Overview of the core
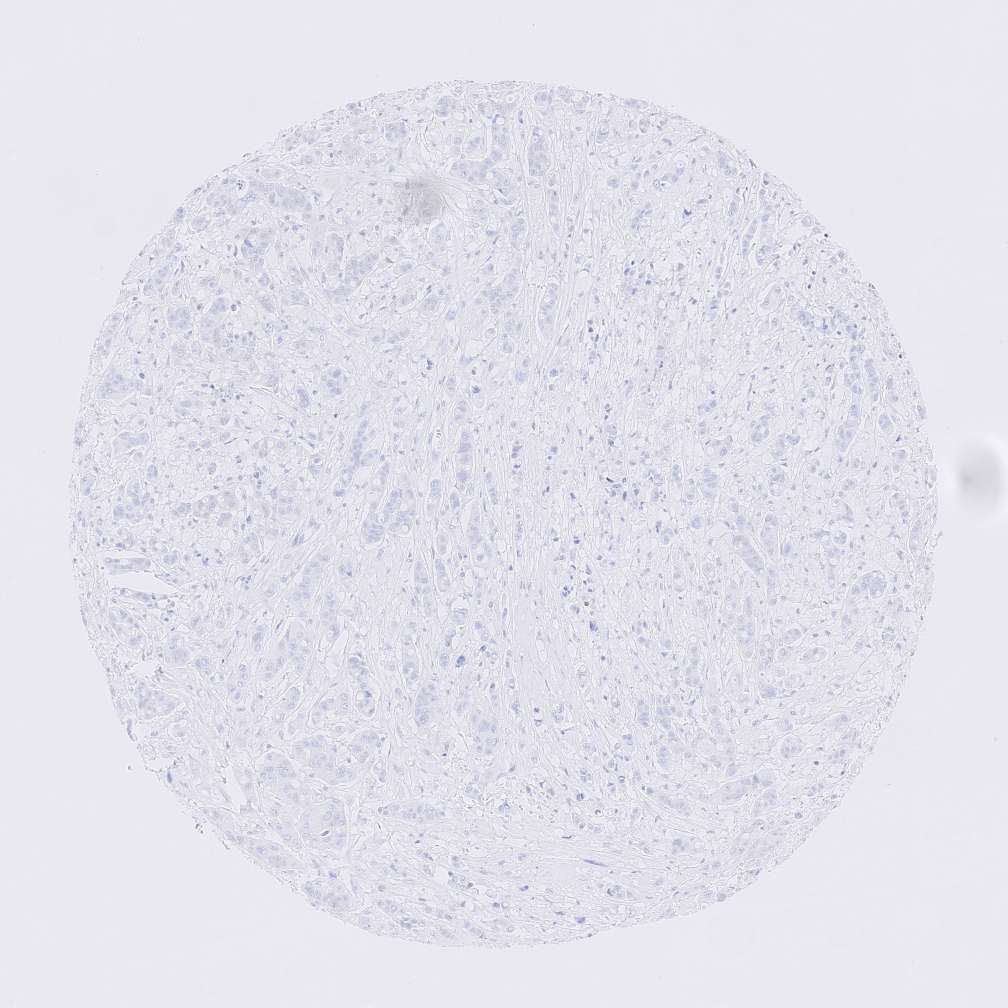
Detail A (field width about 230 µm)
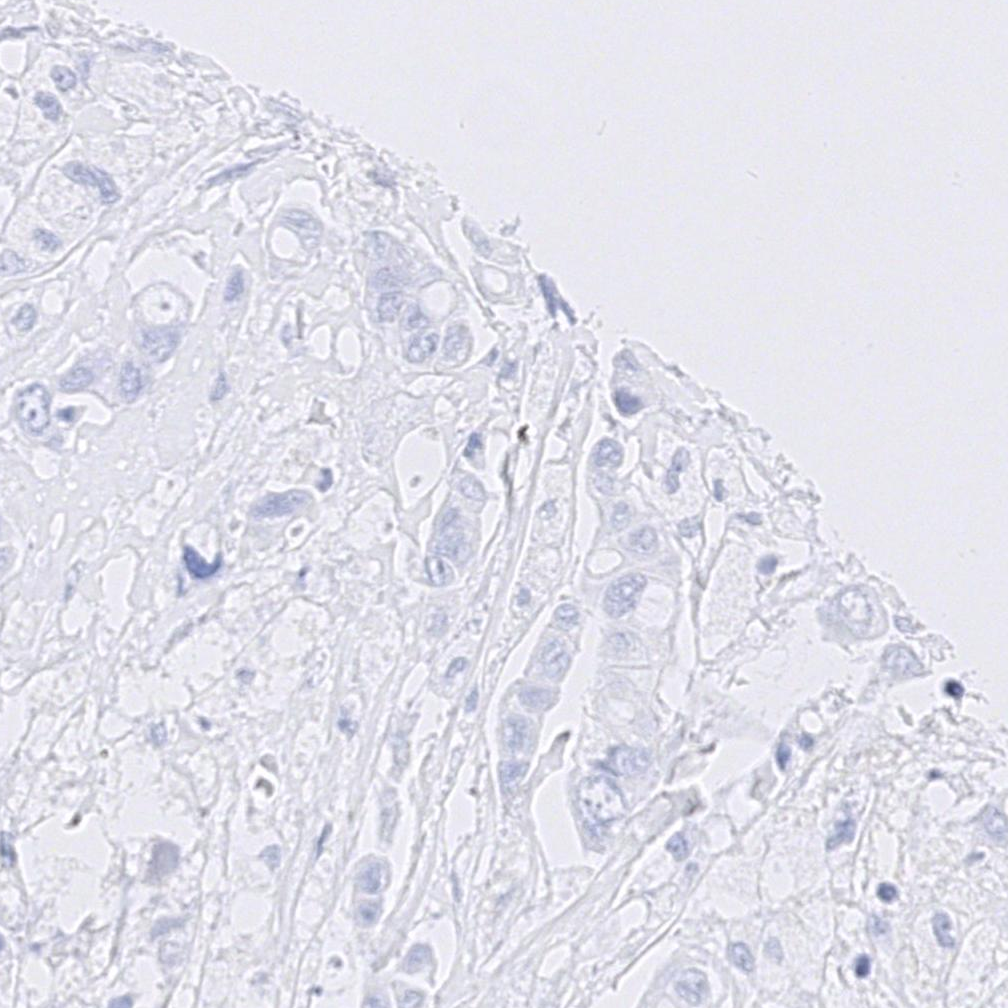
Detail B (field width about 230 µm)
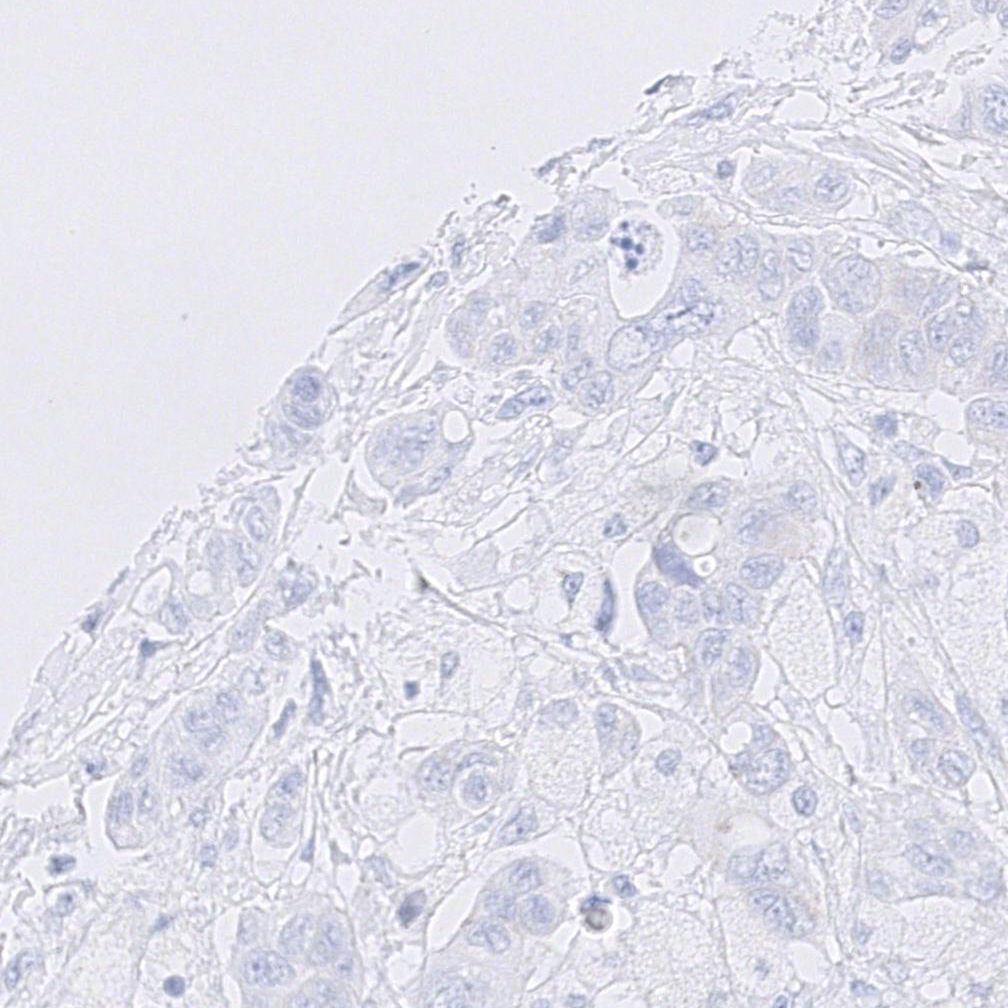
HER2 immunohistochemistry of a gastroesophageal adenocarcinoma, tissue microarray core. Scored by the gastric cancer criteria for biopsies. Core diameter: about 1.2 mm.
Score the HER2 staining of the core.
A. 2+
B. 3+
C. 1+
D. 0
D. 0